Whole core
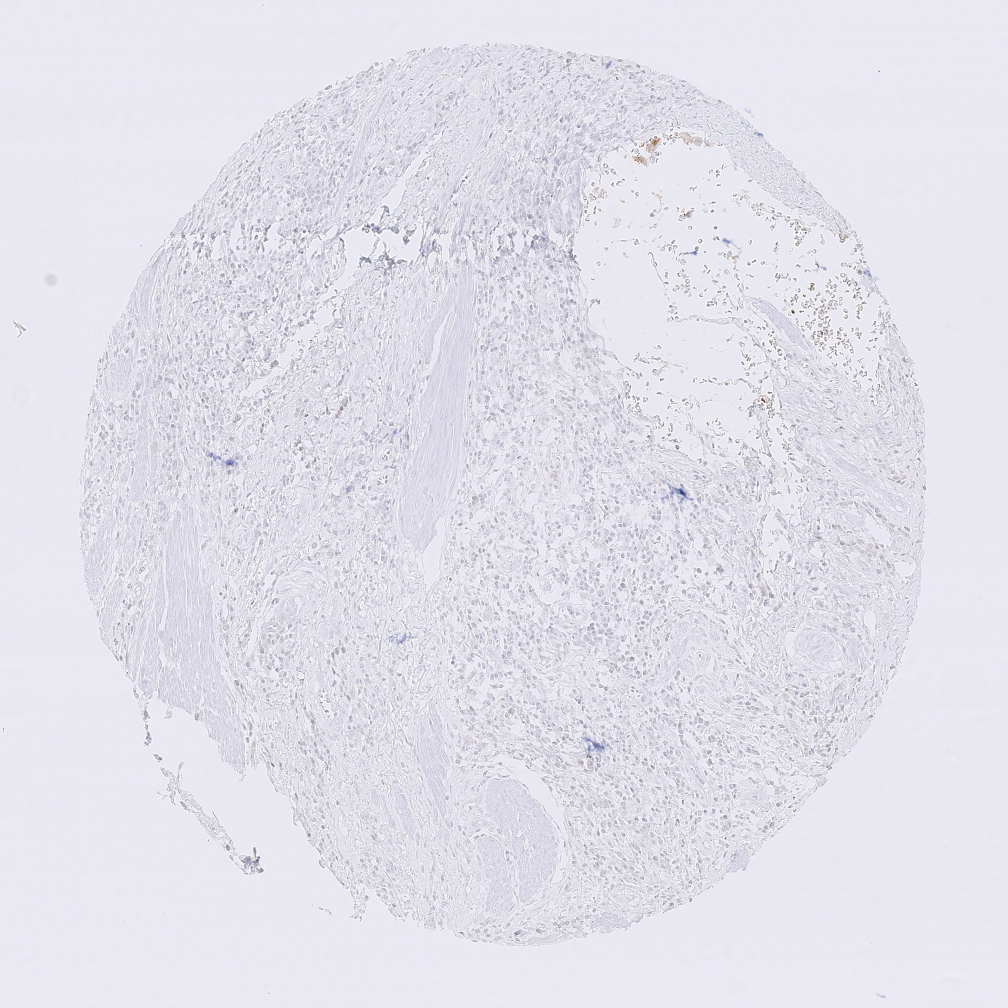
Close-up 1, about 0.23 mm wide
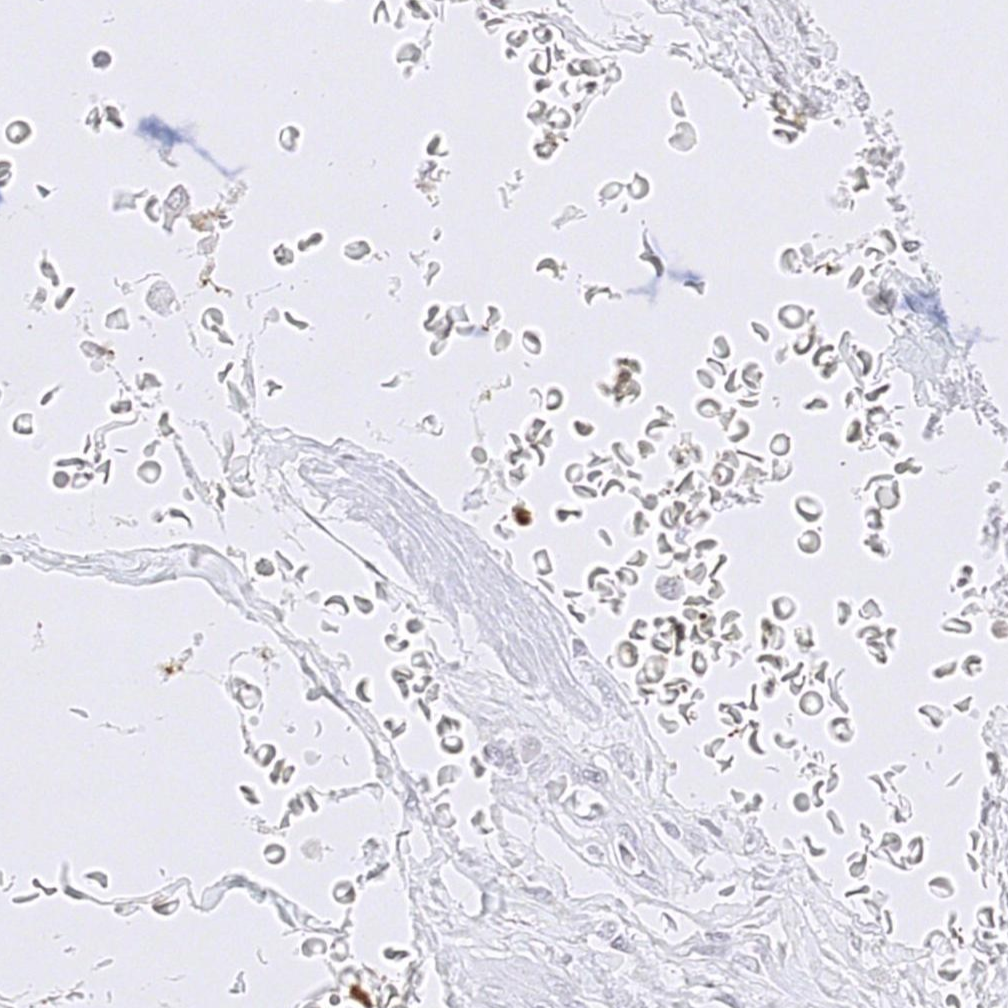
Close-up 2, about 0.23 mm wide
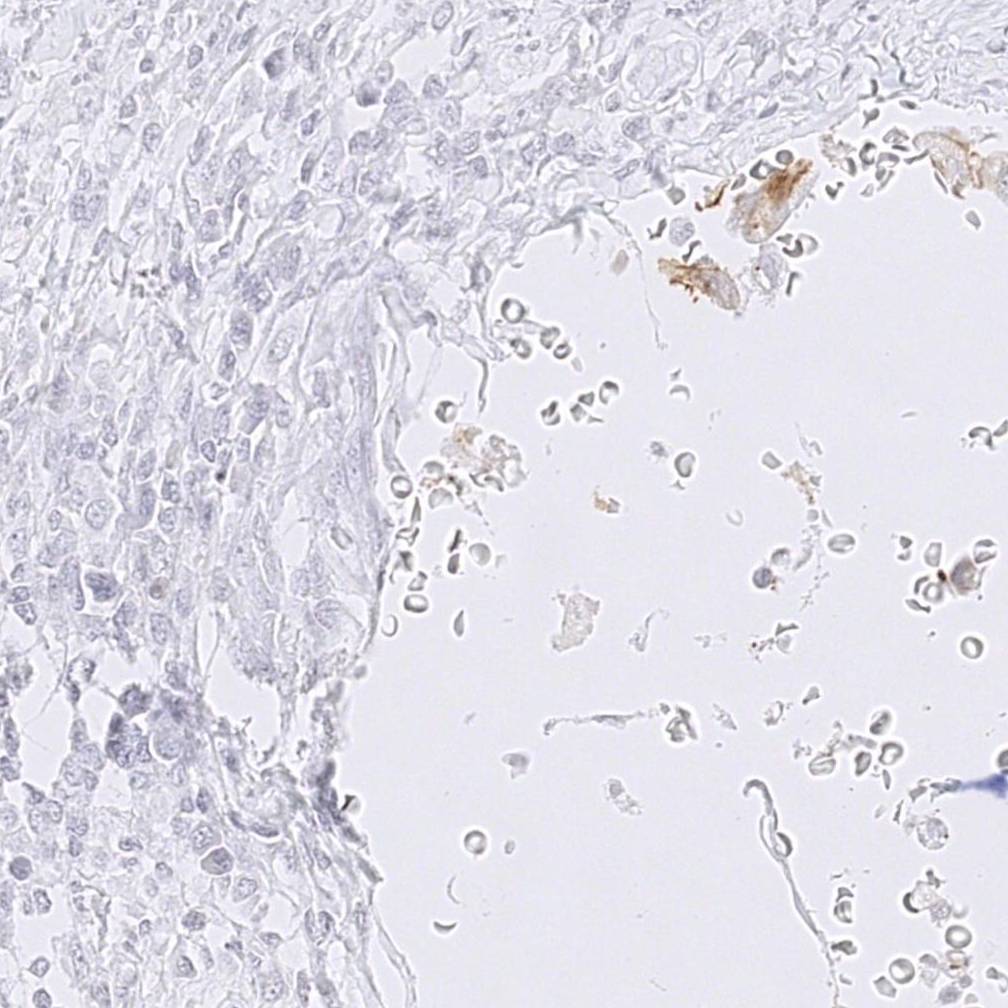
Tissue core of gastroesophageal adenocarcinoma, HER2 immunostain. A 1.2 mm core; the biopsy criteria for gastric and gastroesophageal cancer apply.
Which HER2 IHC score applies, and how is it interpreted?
Negative for HER2 by immunohistochemistry (score 0).